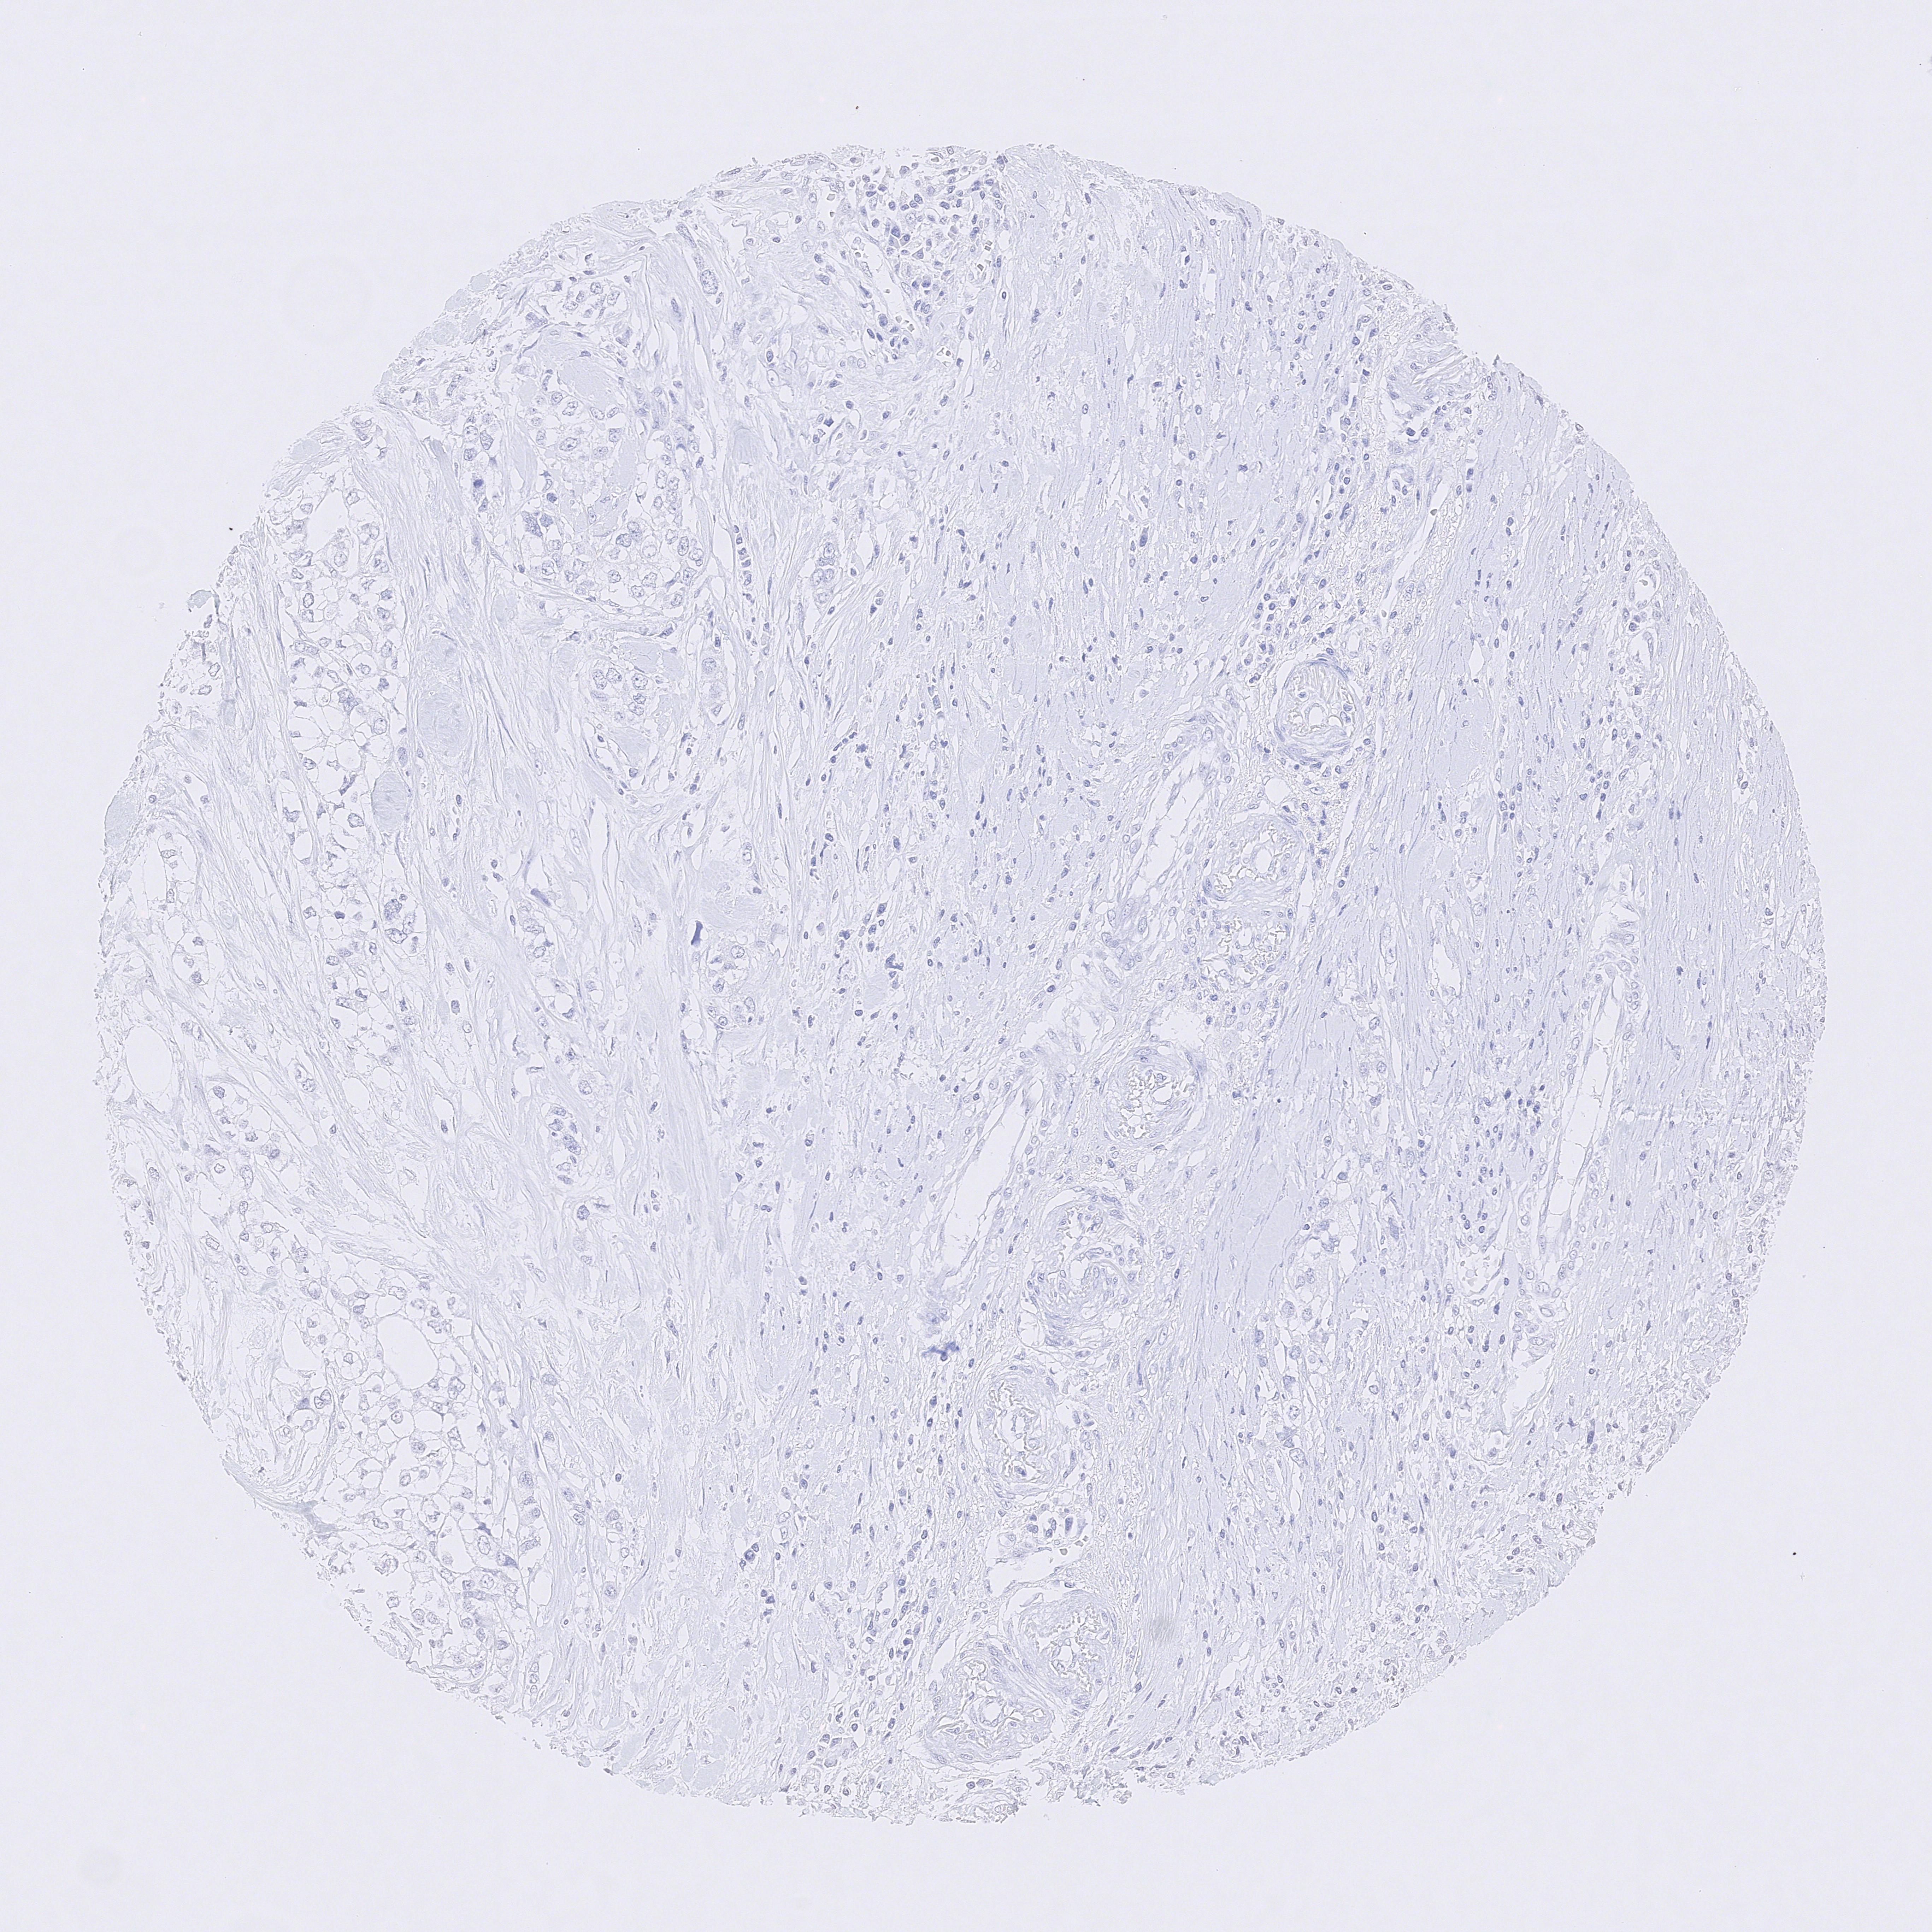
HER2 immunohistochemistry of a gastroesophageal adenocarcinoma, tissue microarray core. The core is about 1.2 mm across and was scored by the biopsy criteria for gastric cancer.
Negative for HER2 by immunohistochemistry (score 0).